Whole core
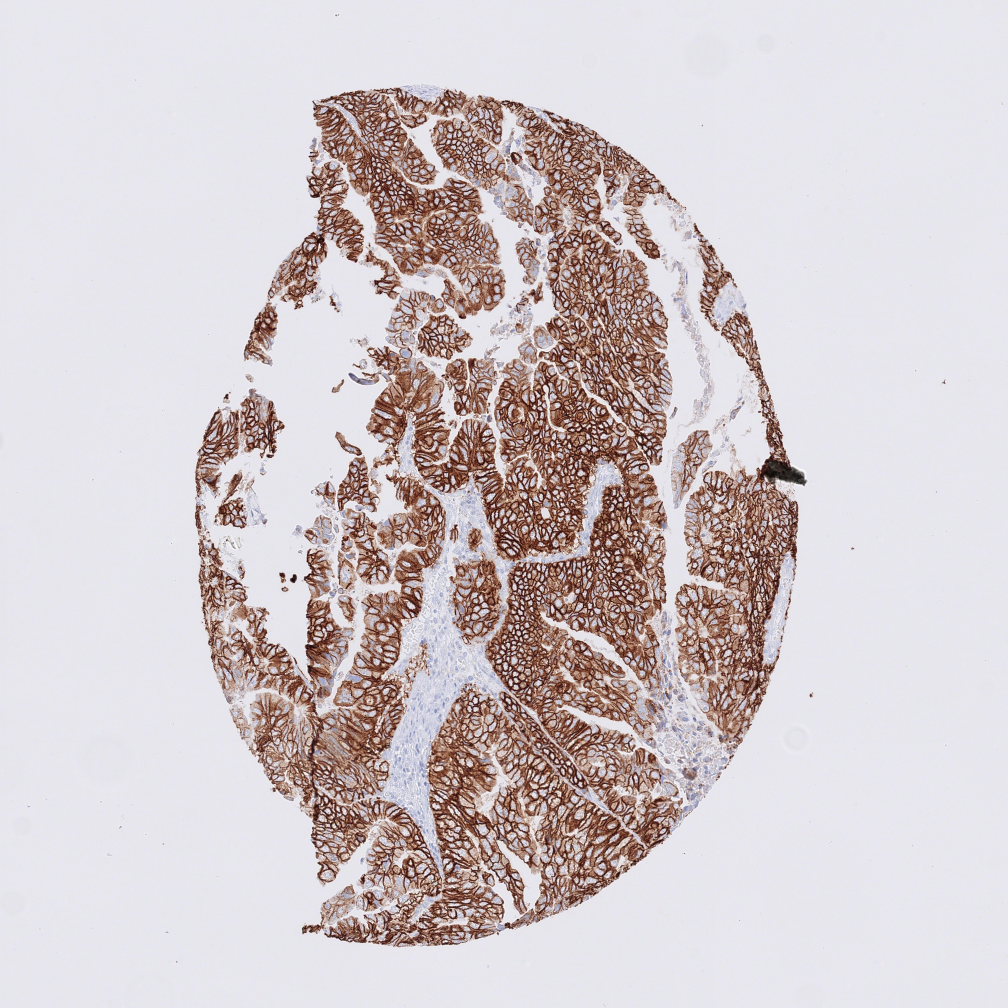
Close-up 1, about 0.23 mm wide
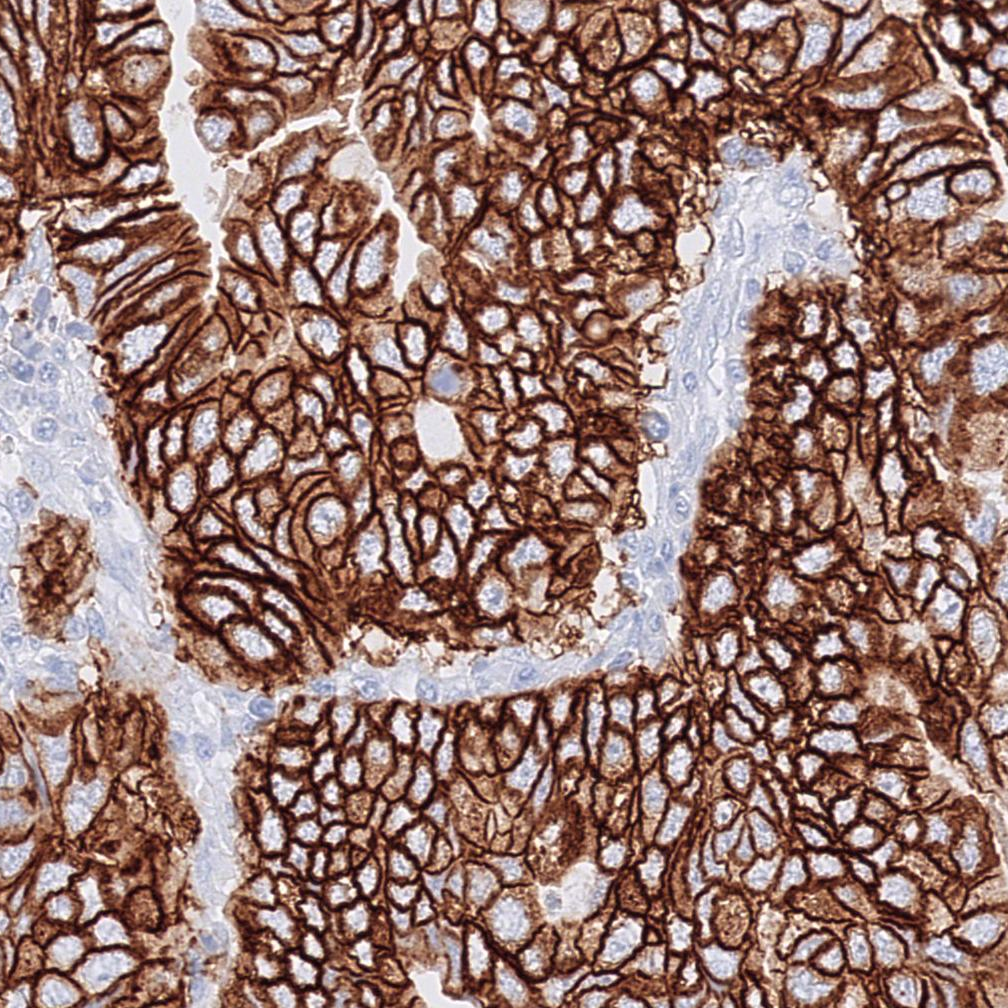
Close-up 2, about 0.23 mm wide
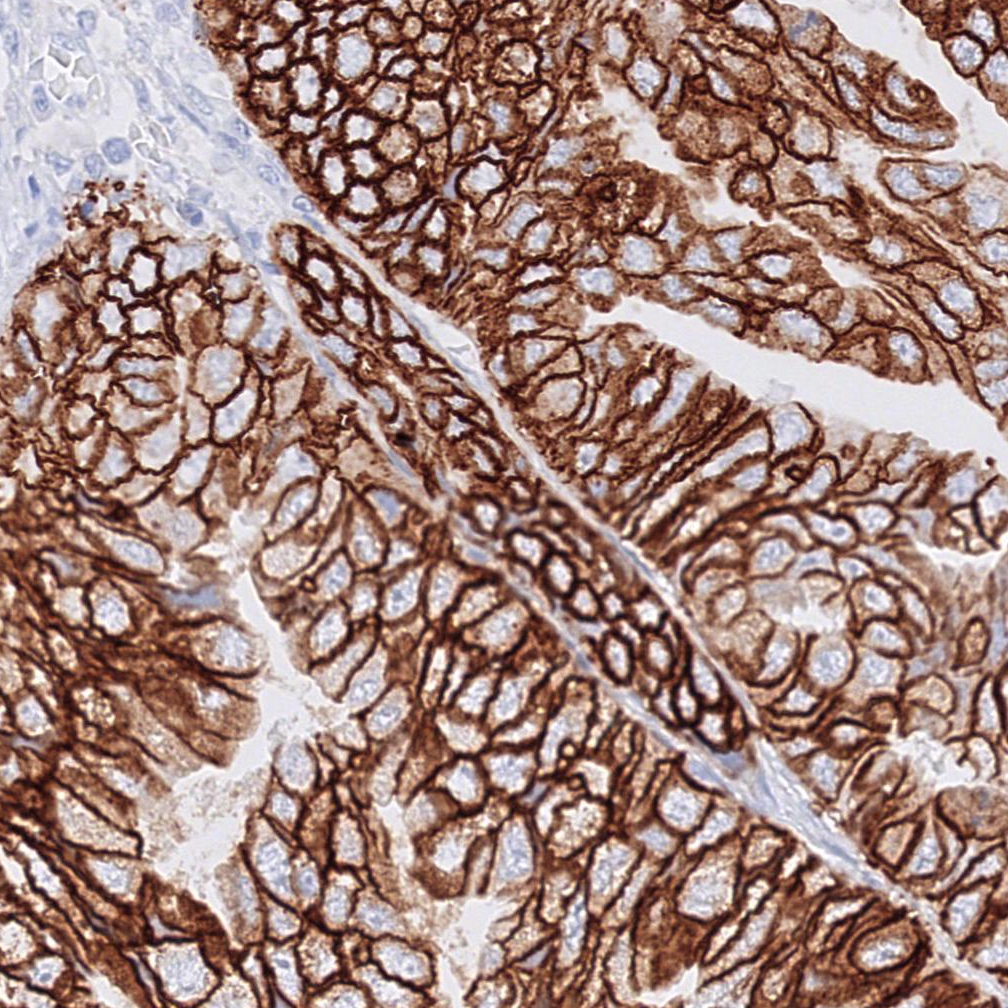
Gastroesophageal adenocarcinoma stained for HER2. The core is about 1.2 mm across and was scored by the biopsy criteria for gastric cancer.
IHC score: 3+
Interpretation: positive